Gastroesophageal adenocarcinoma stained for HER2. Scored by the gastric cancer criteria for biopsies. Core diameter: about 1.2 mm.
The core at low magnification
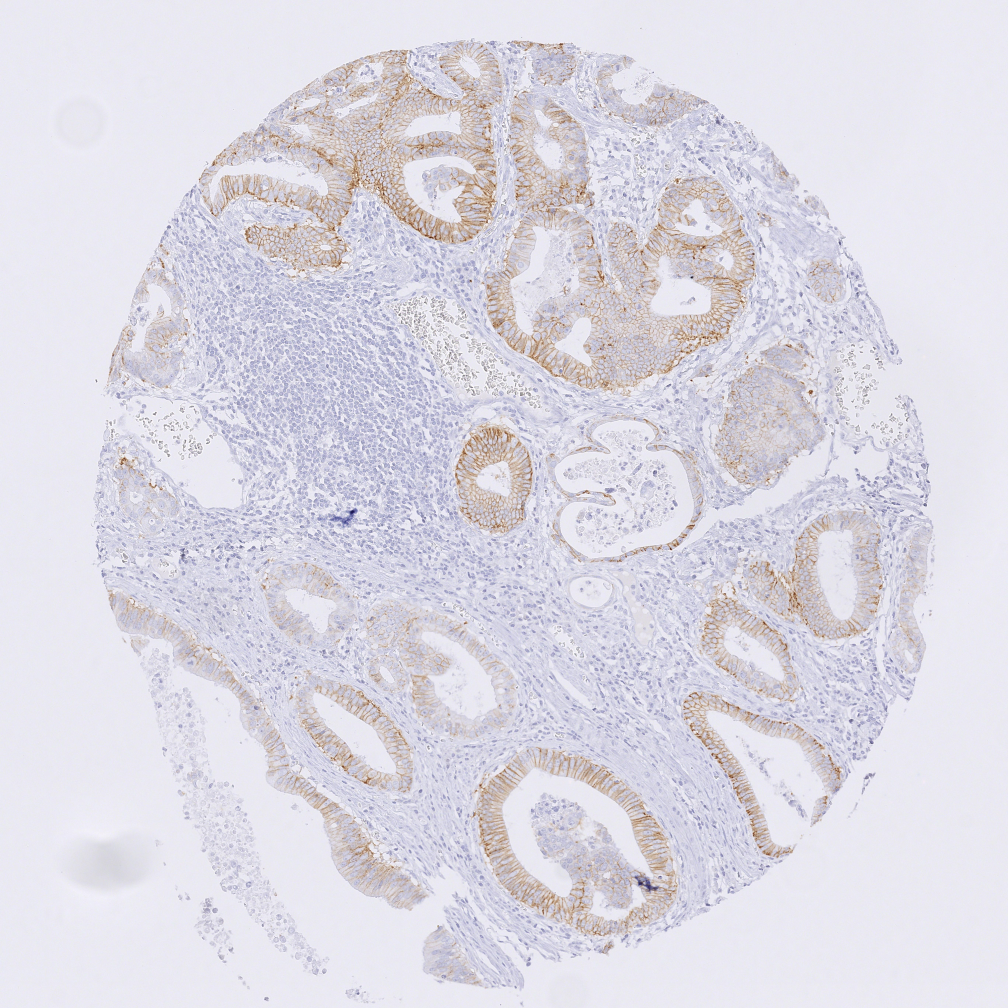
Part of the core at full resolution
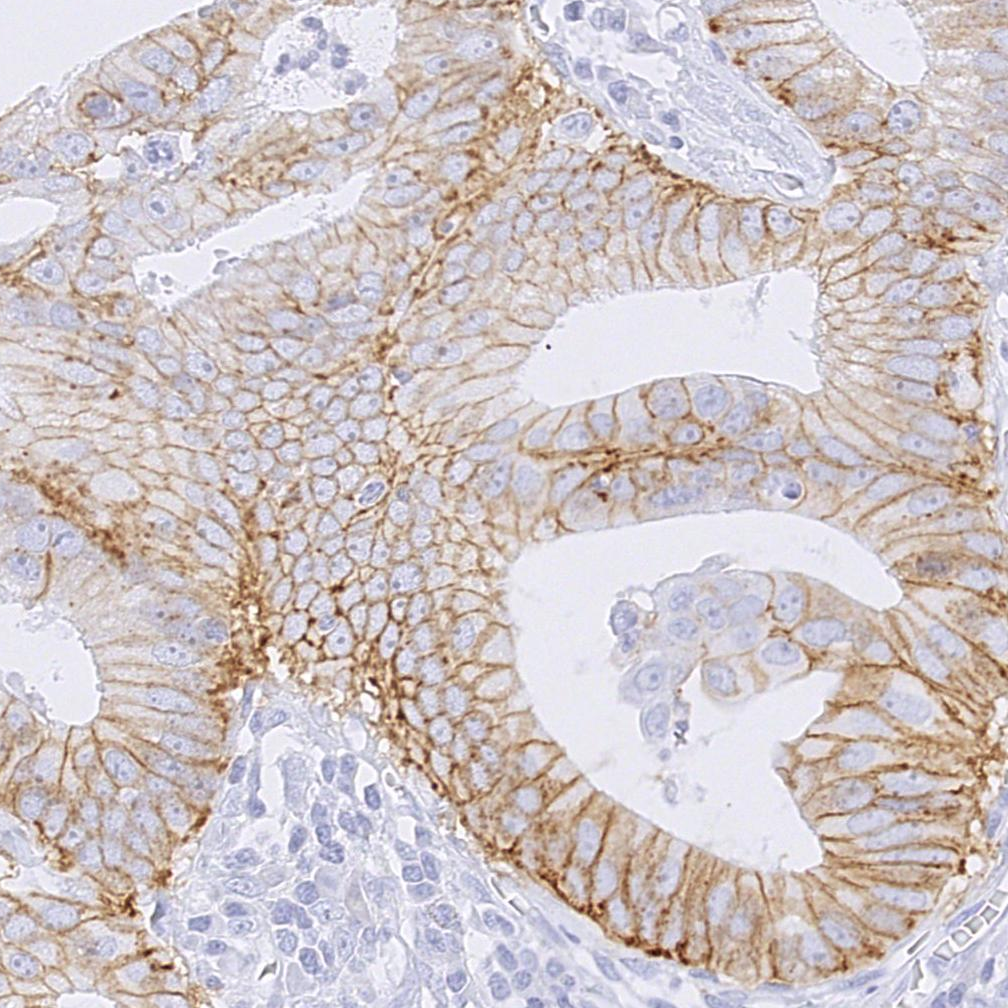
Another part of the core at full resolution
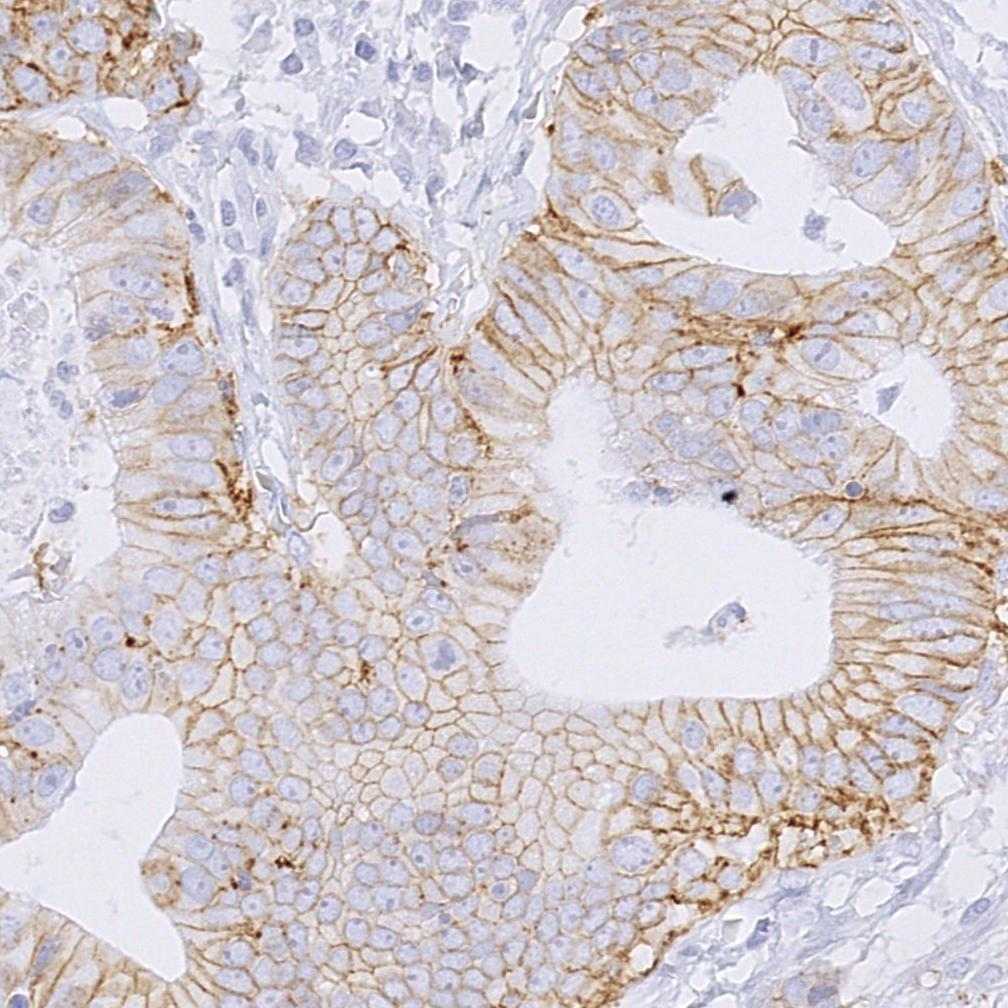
Equivocal for HER2 by immunohistochemistry (score 2+).
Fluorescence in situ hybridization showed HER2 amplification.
Final HER2 status: positive.